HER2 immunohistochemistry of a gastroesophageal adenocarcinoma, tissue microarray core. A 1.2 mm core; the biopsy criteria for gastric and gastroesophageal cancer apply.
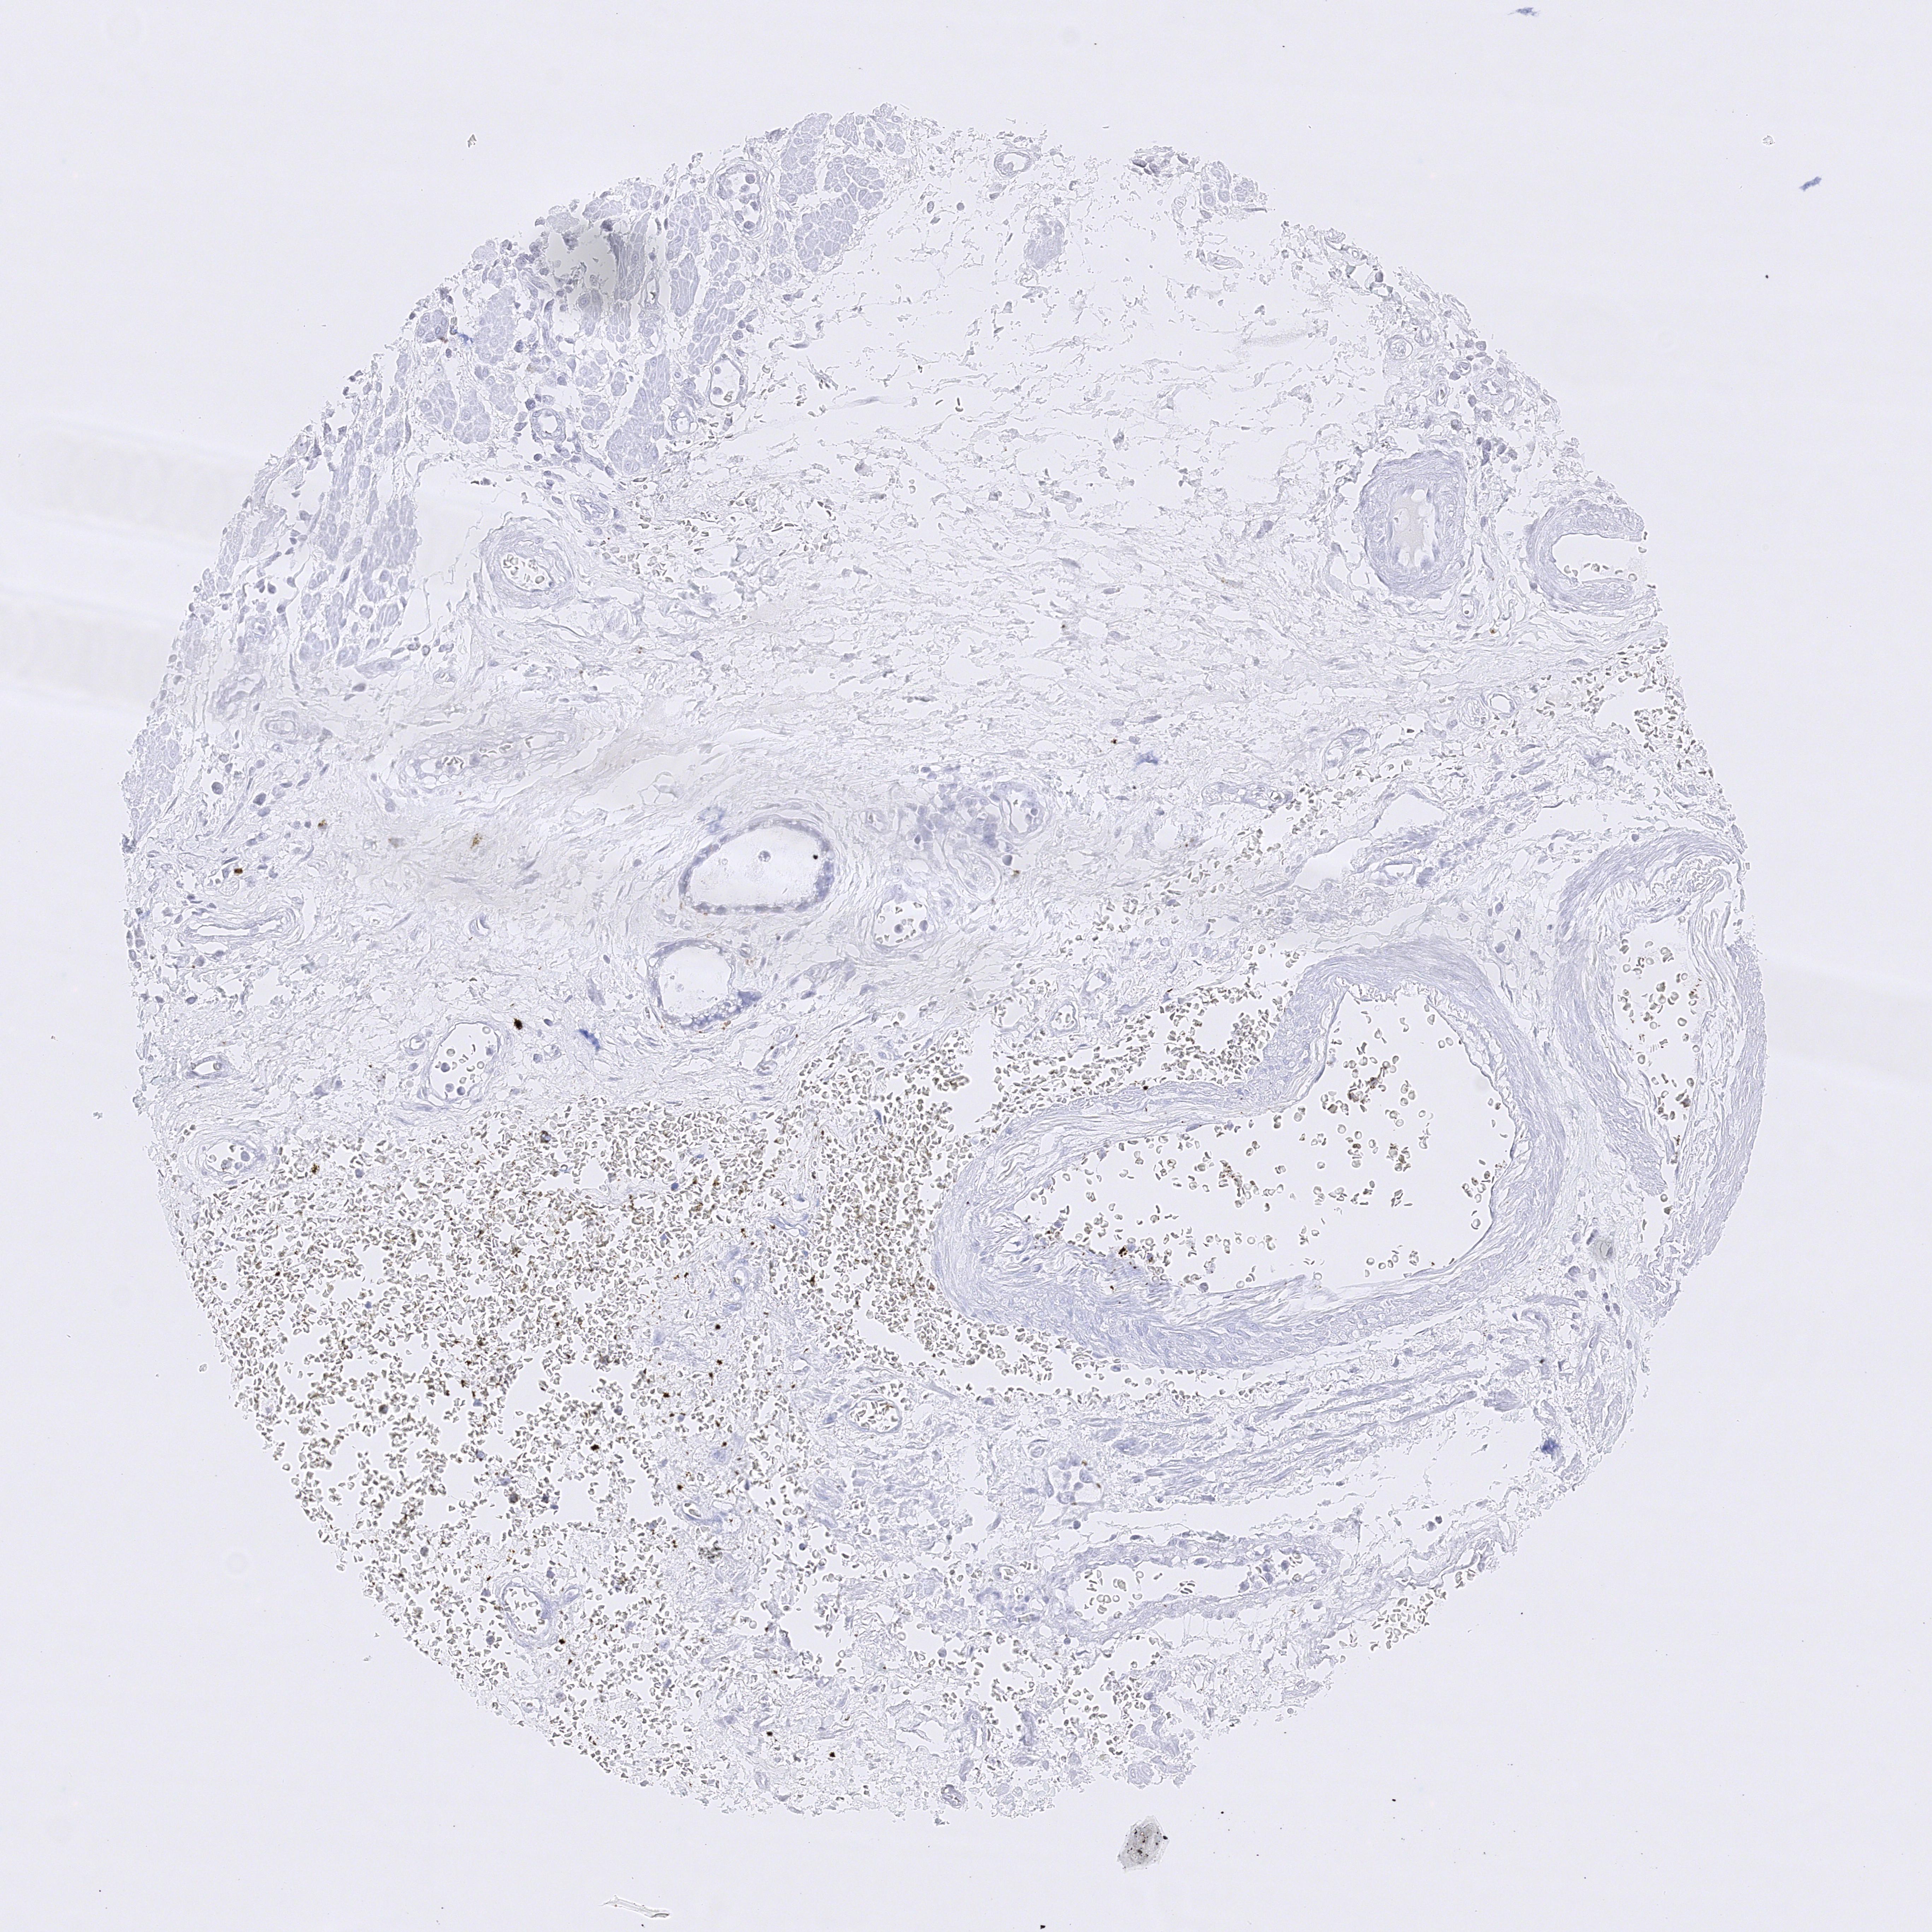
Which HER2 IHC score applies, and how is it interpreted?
Negative for HER2 by immunohistochemistry (score 0).